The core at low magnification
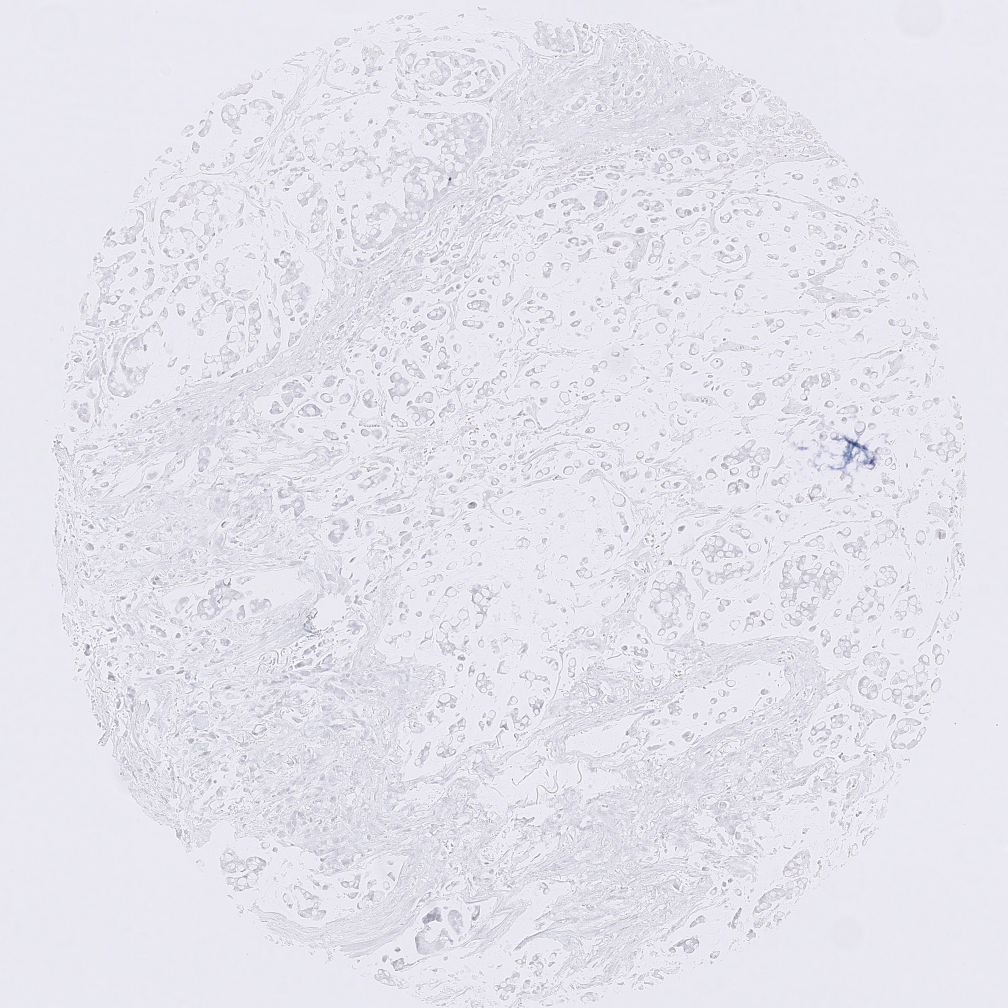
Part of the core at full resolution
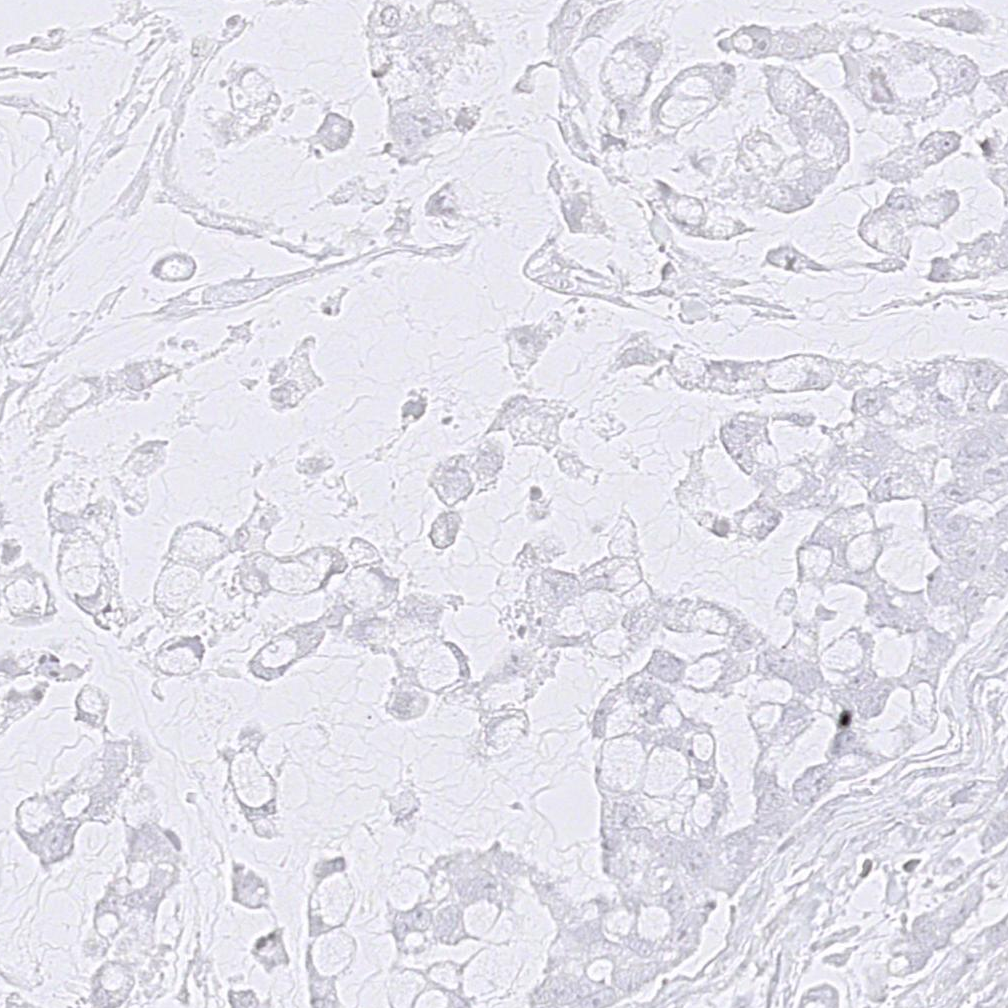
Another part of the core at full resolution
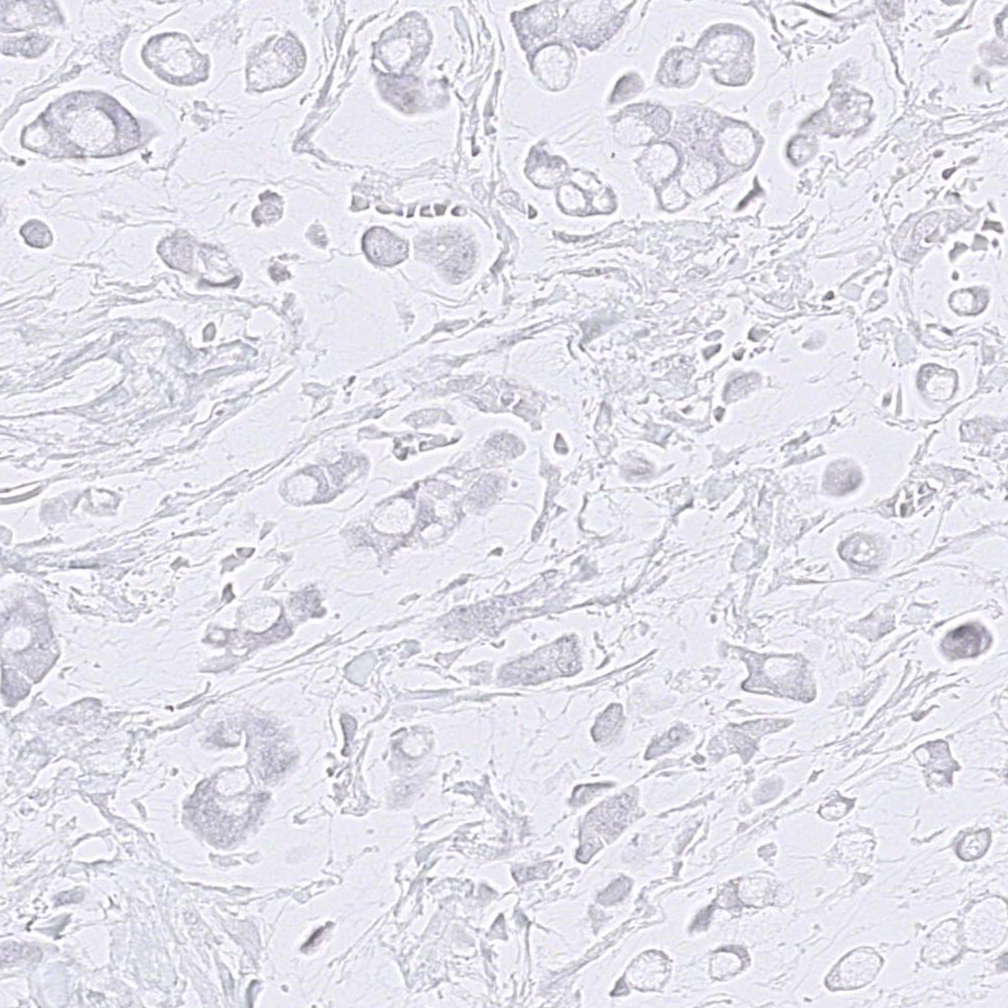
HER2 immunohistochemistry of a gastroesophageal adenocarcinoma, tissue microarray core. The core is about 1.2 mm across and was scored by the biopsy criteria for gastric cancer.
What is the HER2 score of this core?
HER2 IHC score: 0, negative. This score means no membrane staining, or staining in fewer than 5 tumor cells.